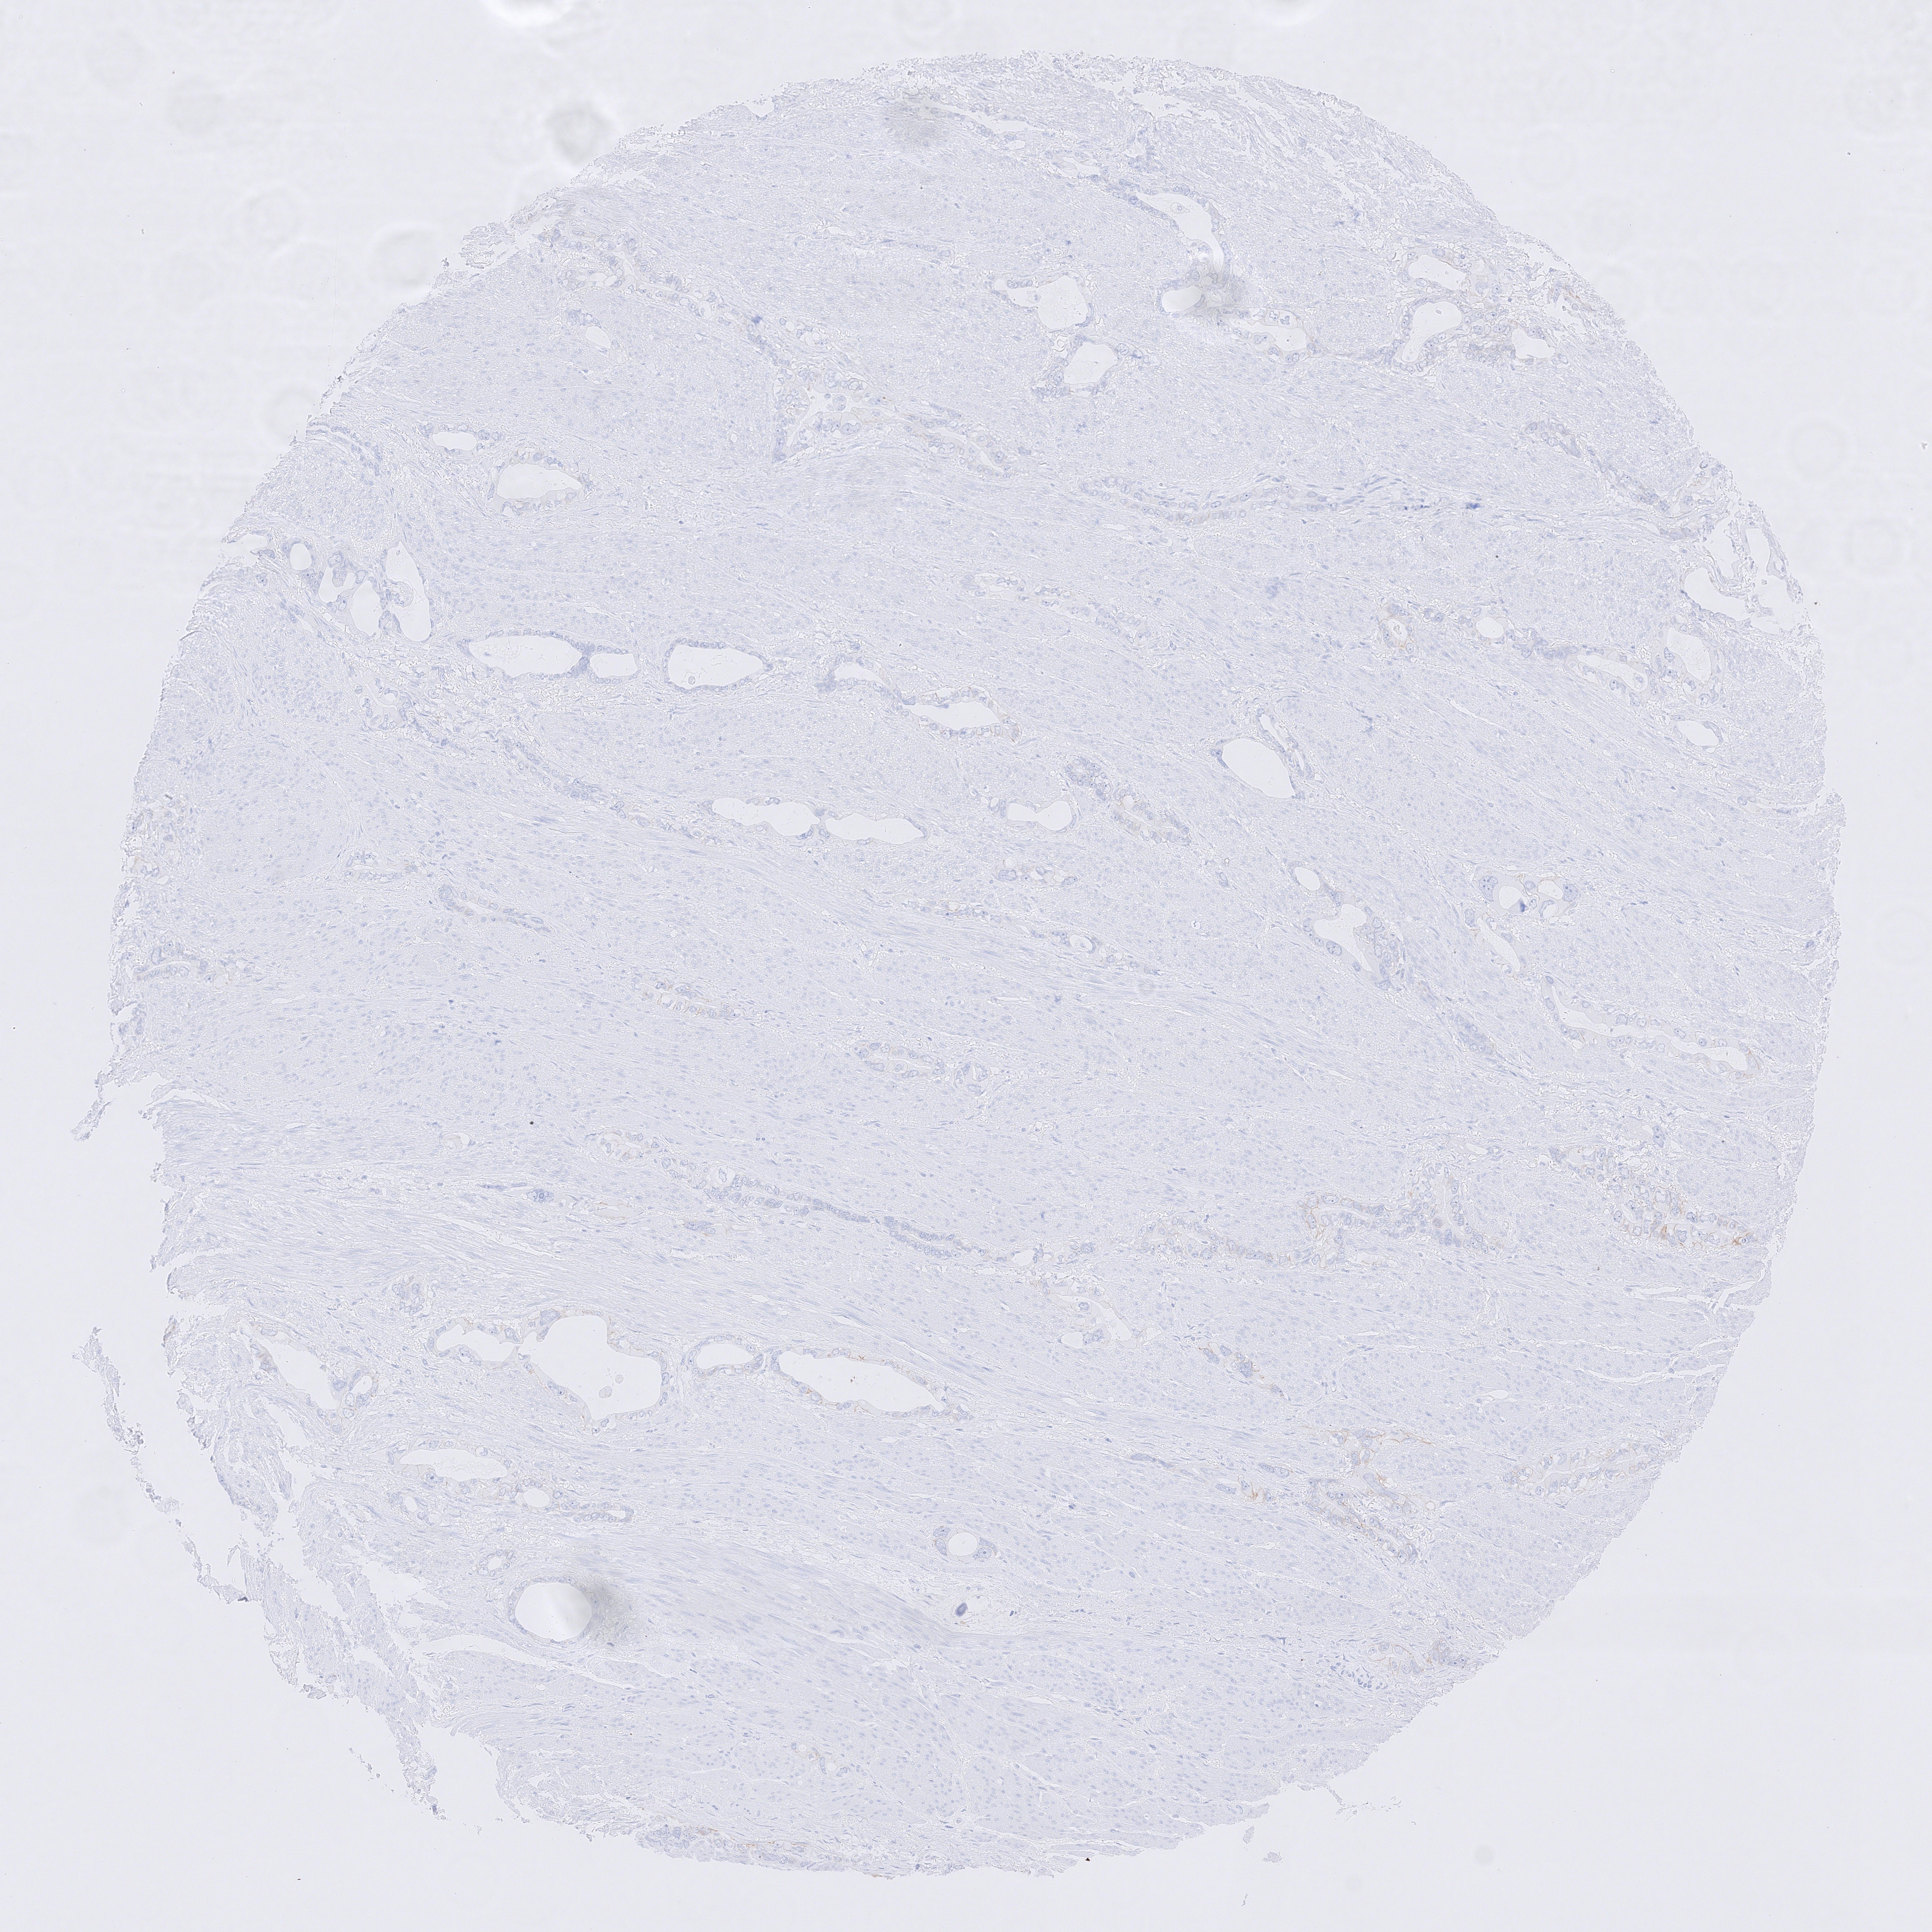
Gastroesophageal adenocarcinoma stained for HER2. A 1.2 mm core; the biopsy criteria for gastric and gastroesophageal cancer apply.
The core is HER2-negative.